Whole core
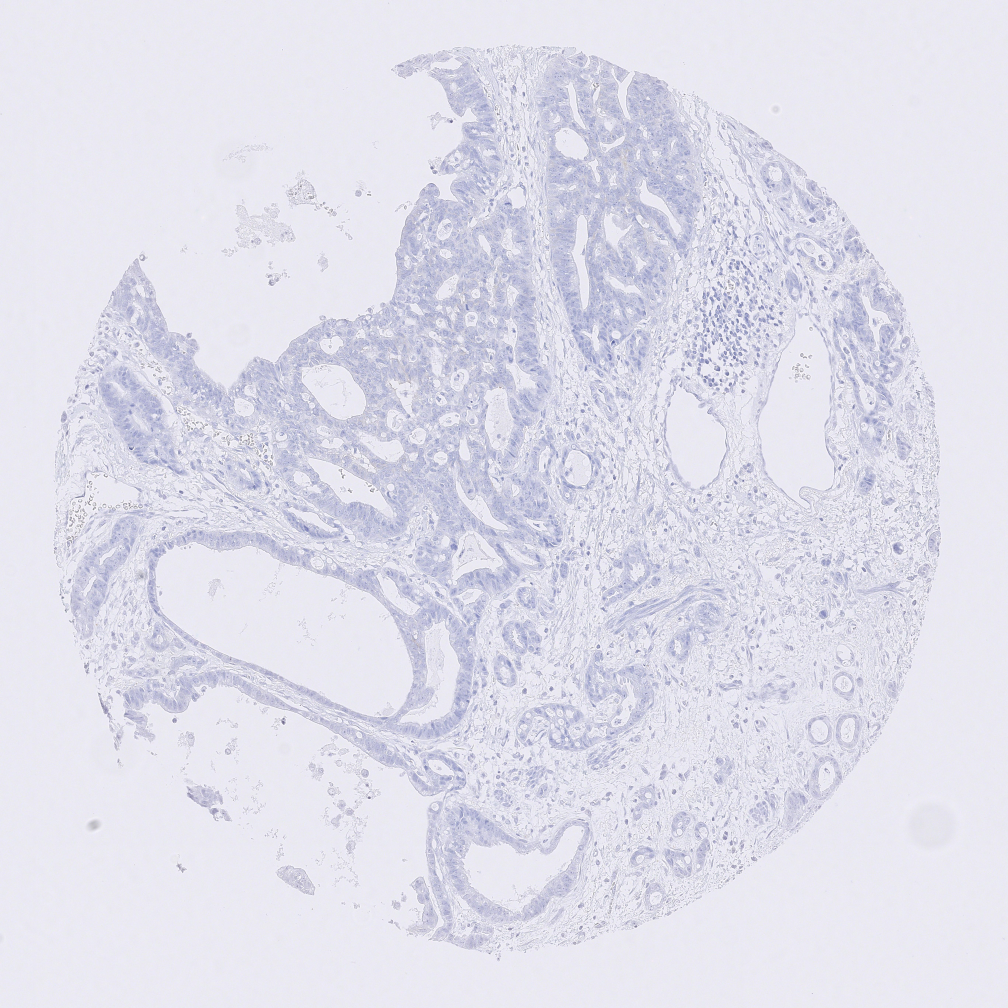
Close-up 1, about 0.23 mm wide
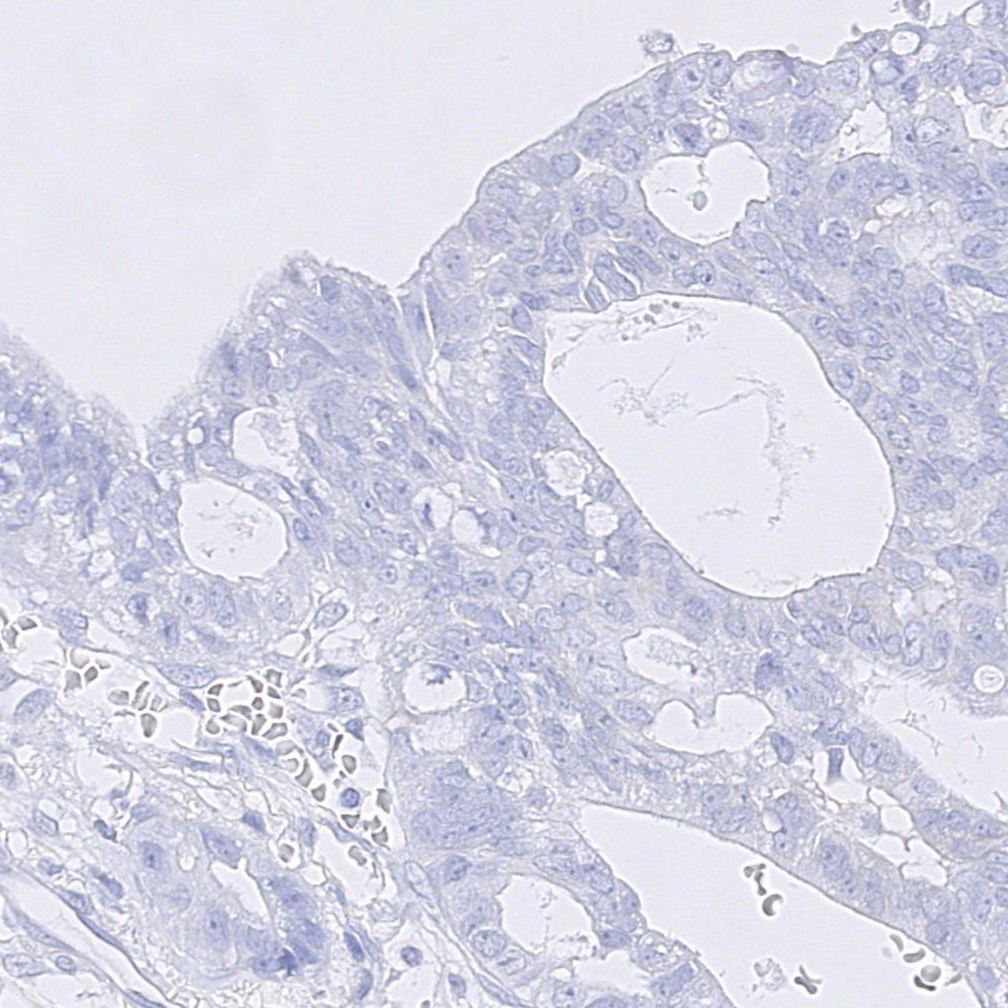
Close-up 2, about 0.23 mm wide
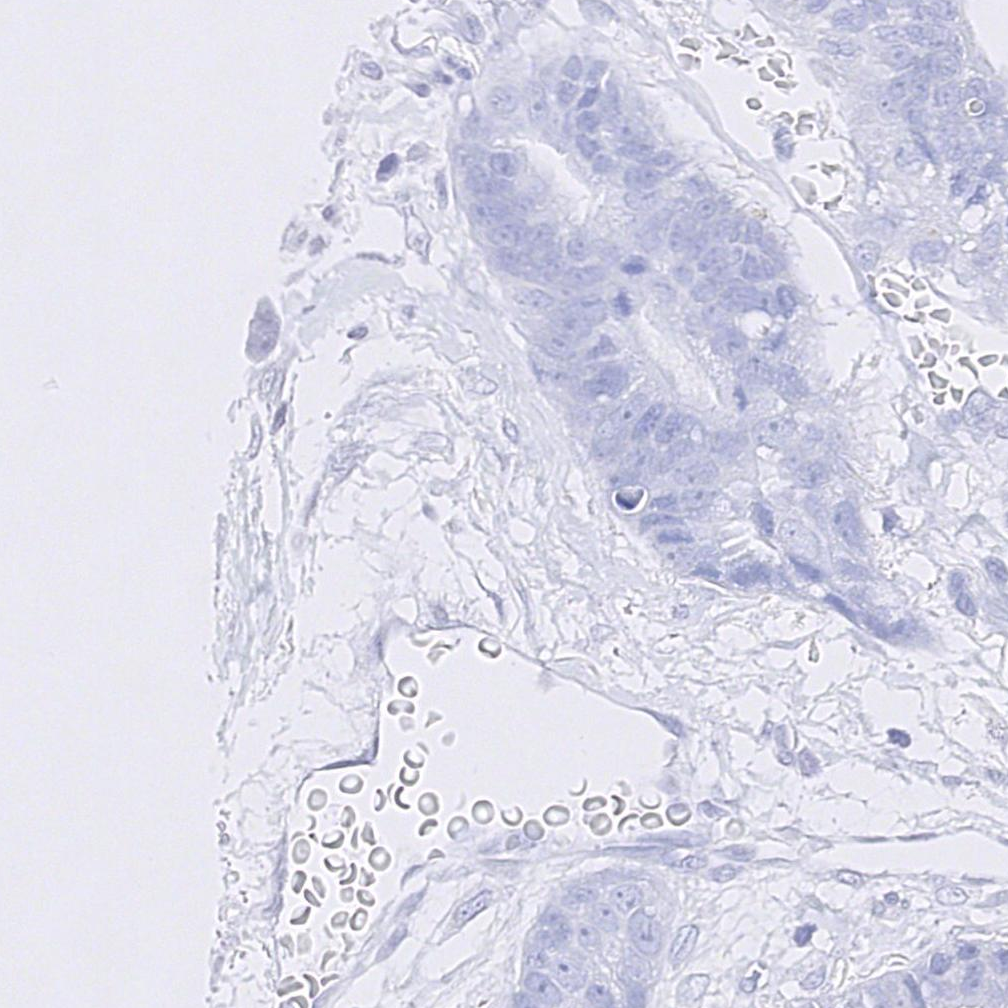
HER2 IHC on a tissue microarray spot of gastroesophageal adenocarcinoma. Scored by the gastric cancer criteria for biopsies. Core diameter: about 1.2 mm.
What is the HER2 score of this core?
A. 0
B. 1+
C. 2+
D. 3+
A. 0